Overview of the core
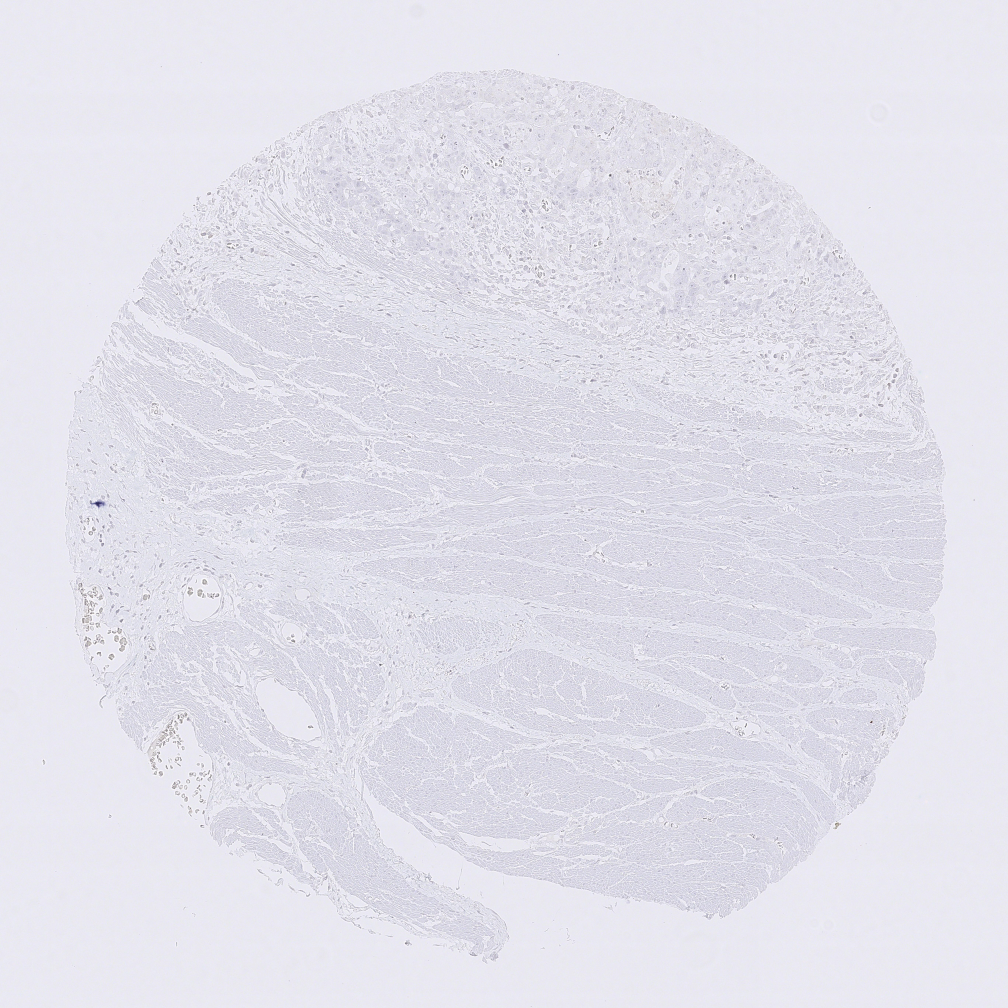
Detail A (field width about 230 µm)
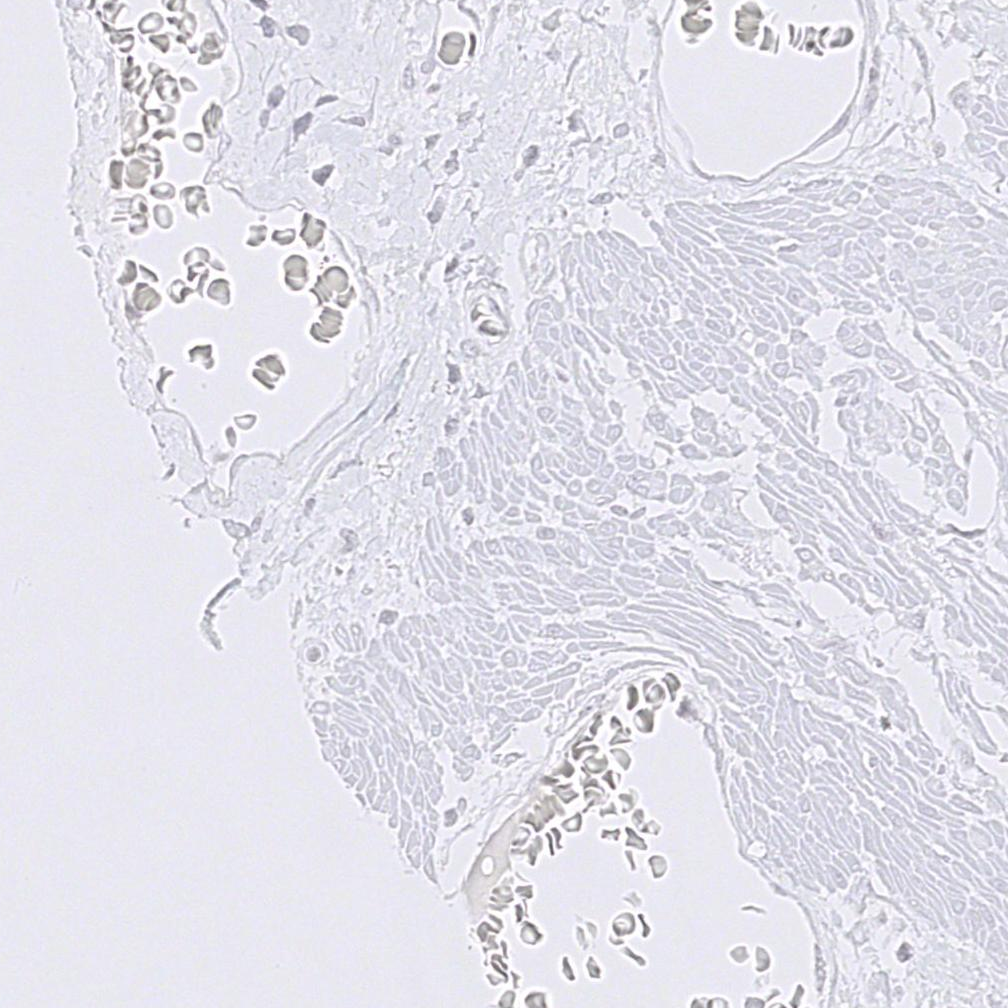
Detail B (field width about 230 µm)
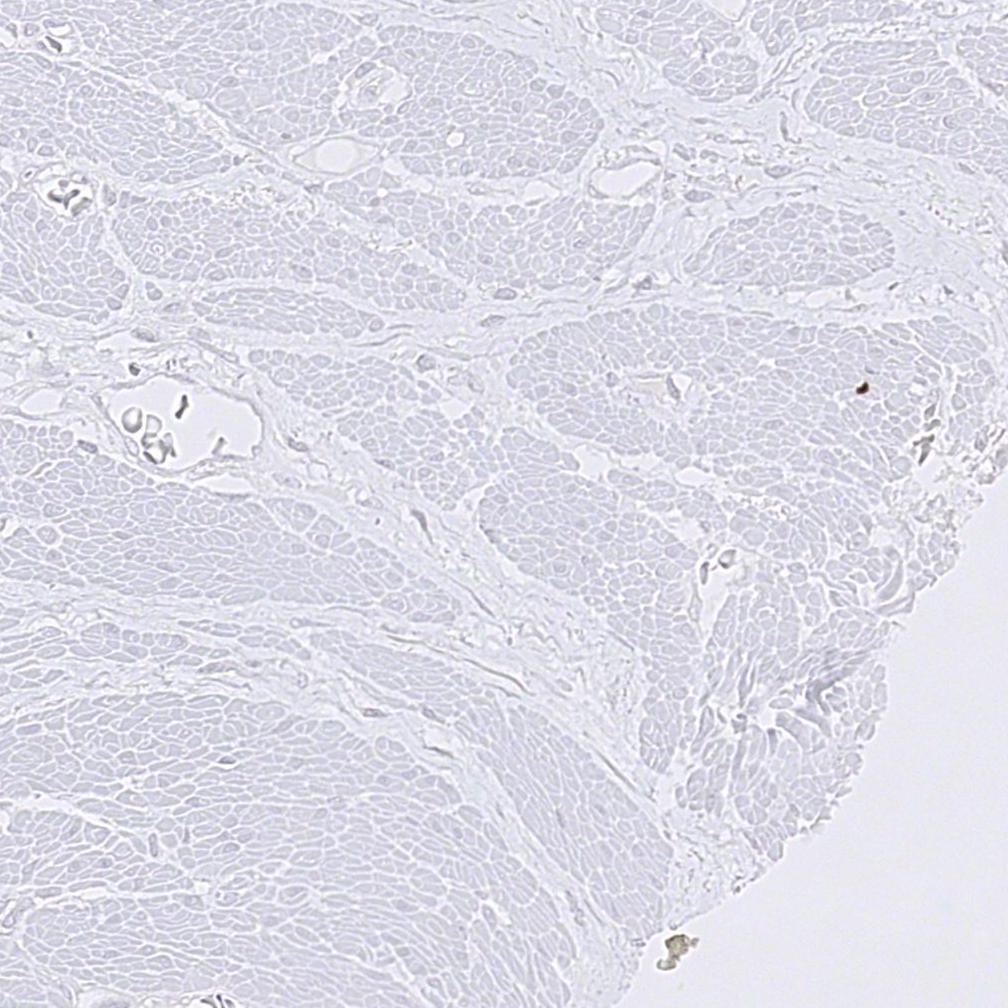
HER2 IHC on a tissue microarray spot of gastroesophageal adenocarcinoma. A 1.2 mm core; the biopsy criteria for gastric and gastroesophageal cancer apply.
IHC score: 0 (negative).